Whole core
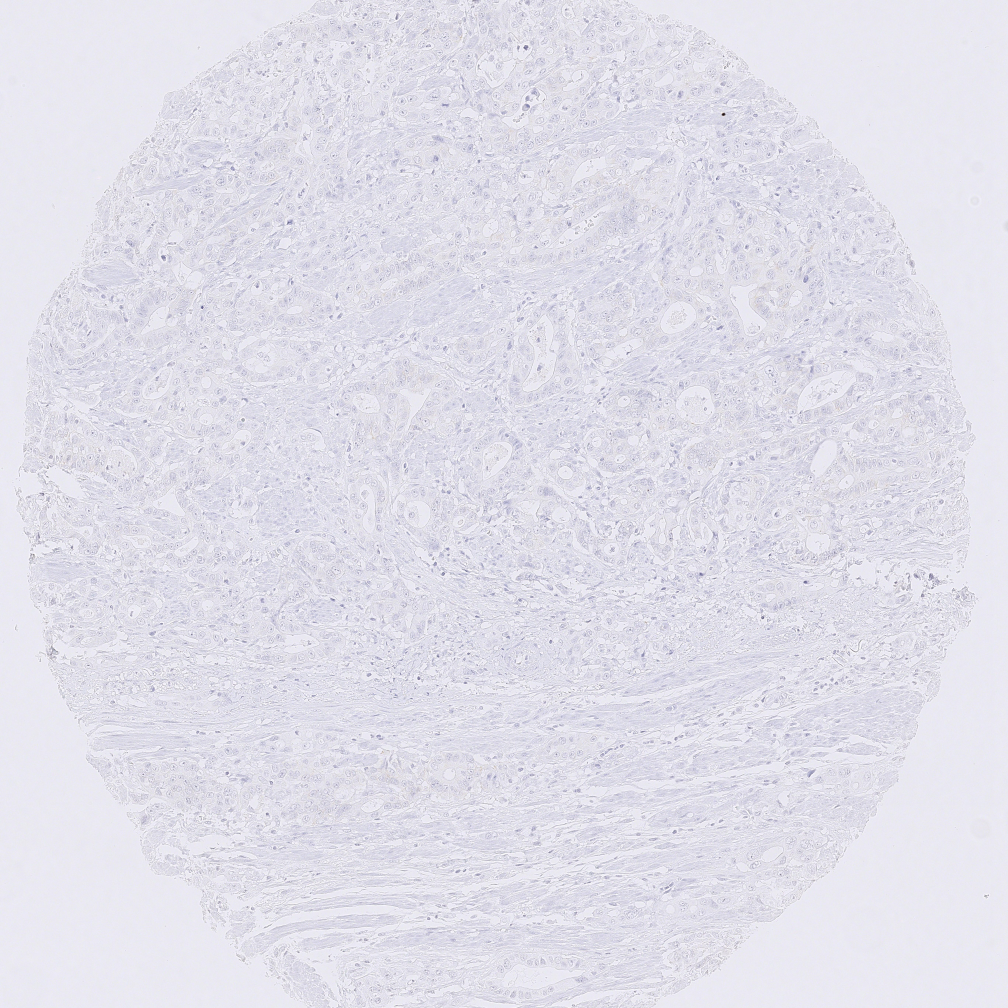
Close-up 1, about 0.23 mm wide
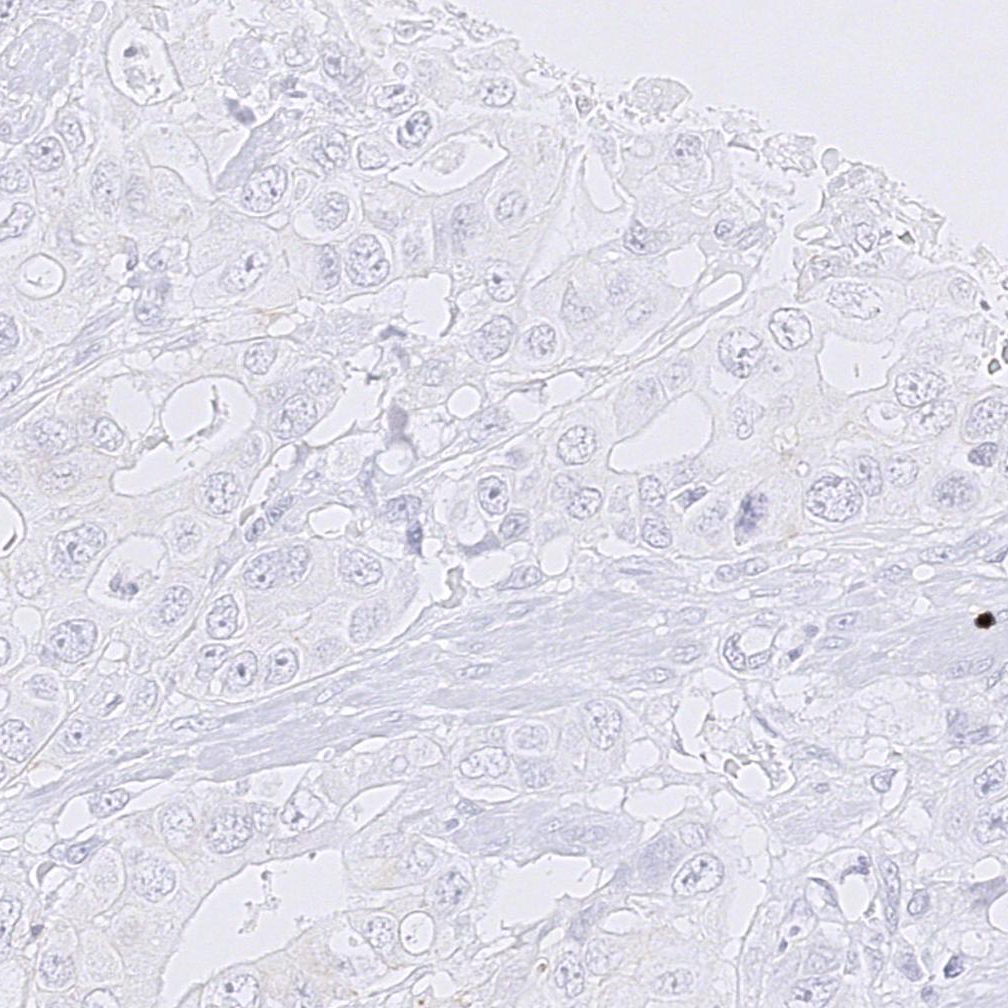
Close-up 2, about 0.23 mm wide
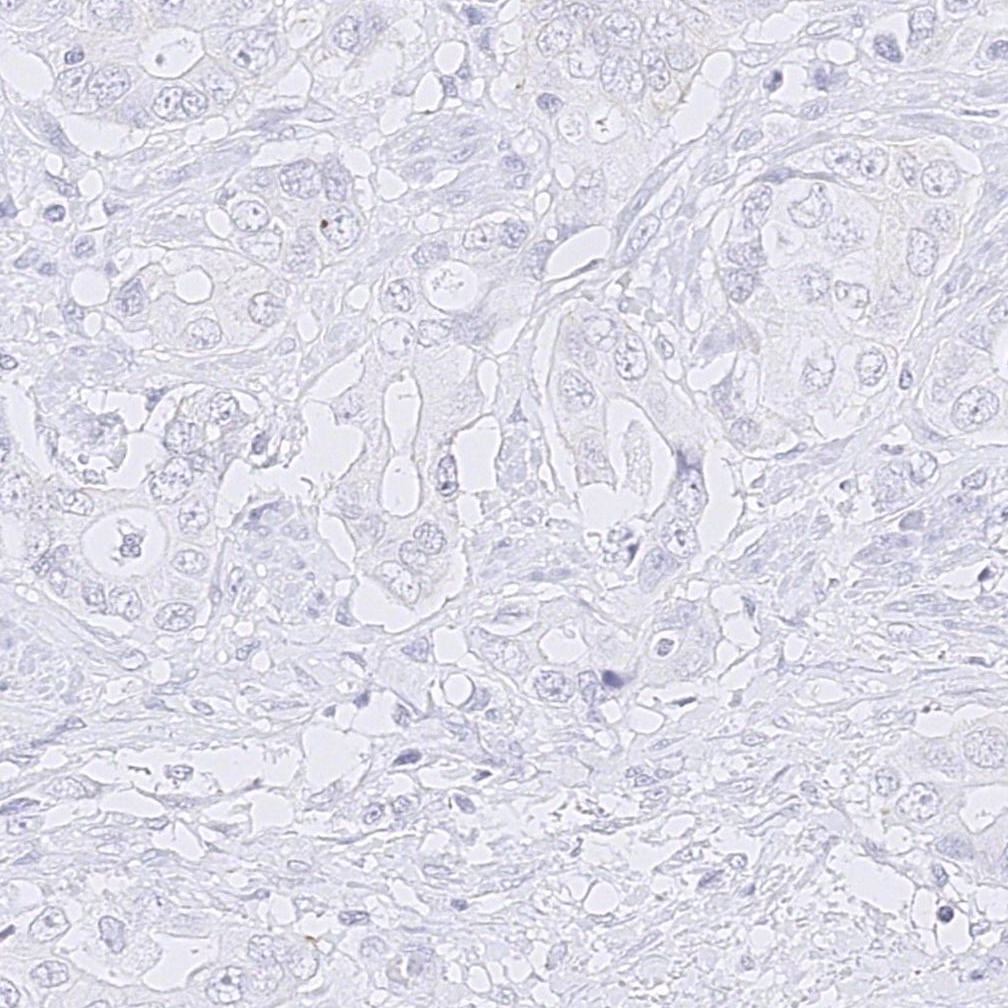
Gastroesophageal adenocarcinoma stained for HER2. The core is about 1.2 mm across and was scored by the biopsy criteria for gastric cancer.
HER2 score 0, defined as no group of 5 or more tumor cells with membrane staining. The result is negative.